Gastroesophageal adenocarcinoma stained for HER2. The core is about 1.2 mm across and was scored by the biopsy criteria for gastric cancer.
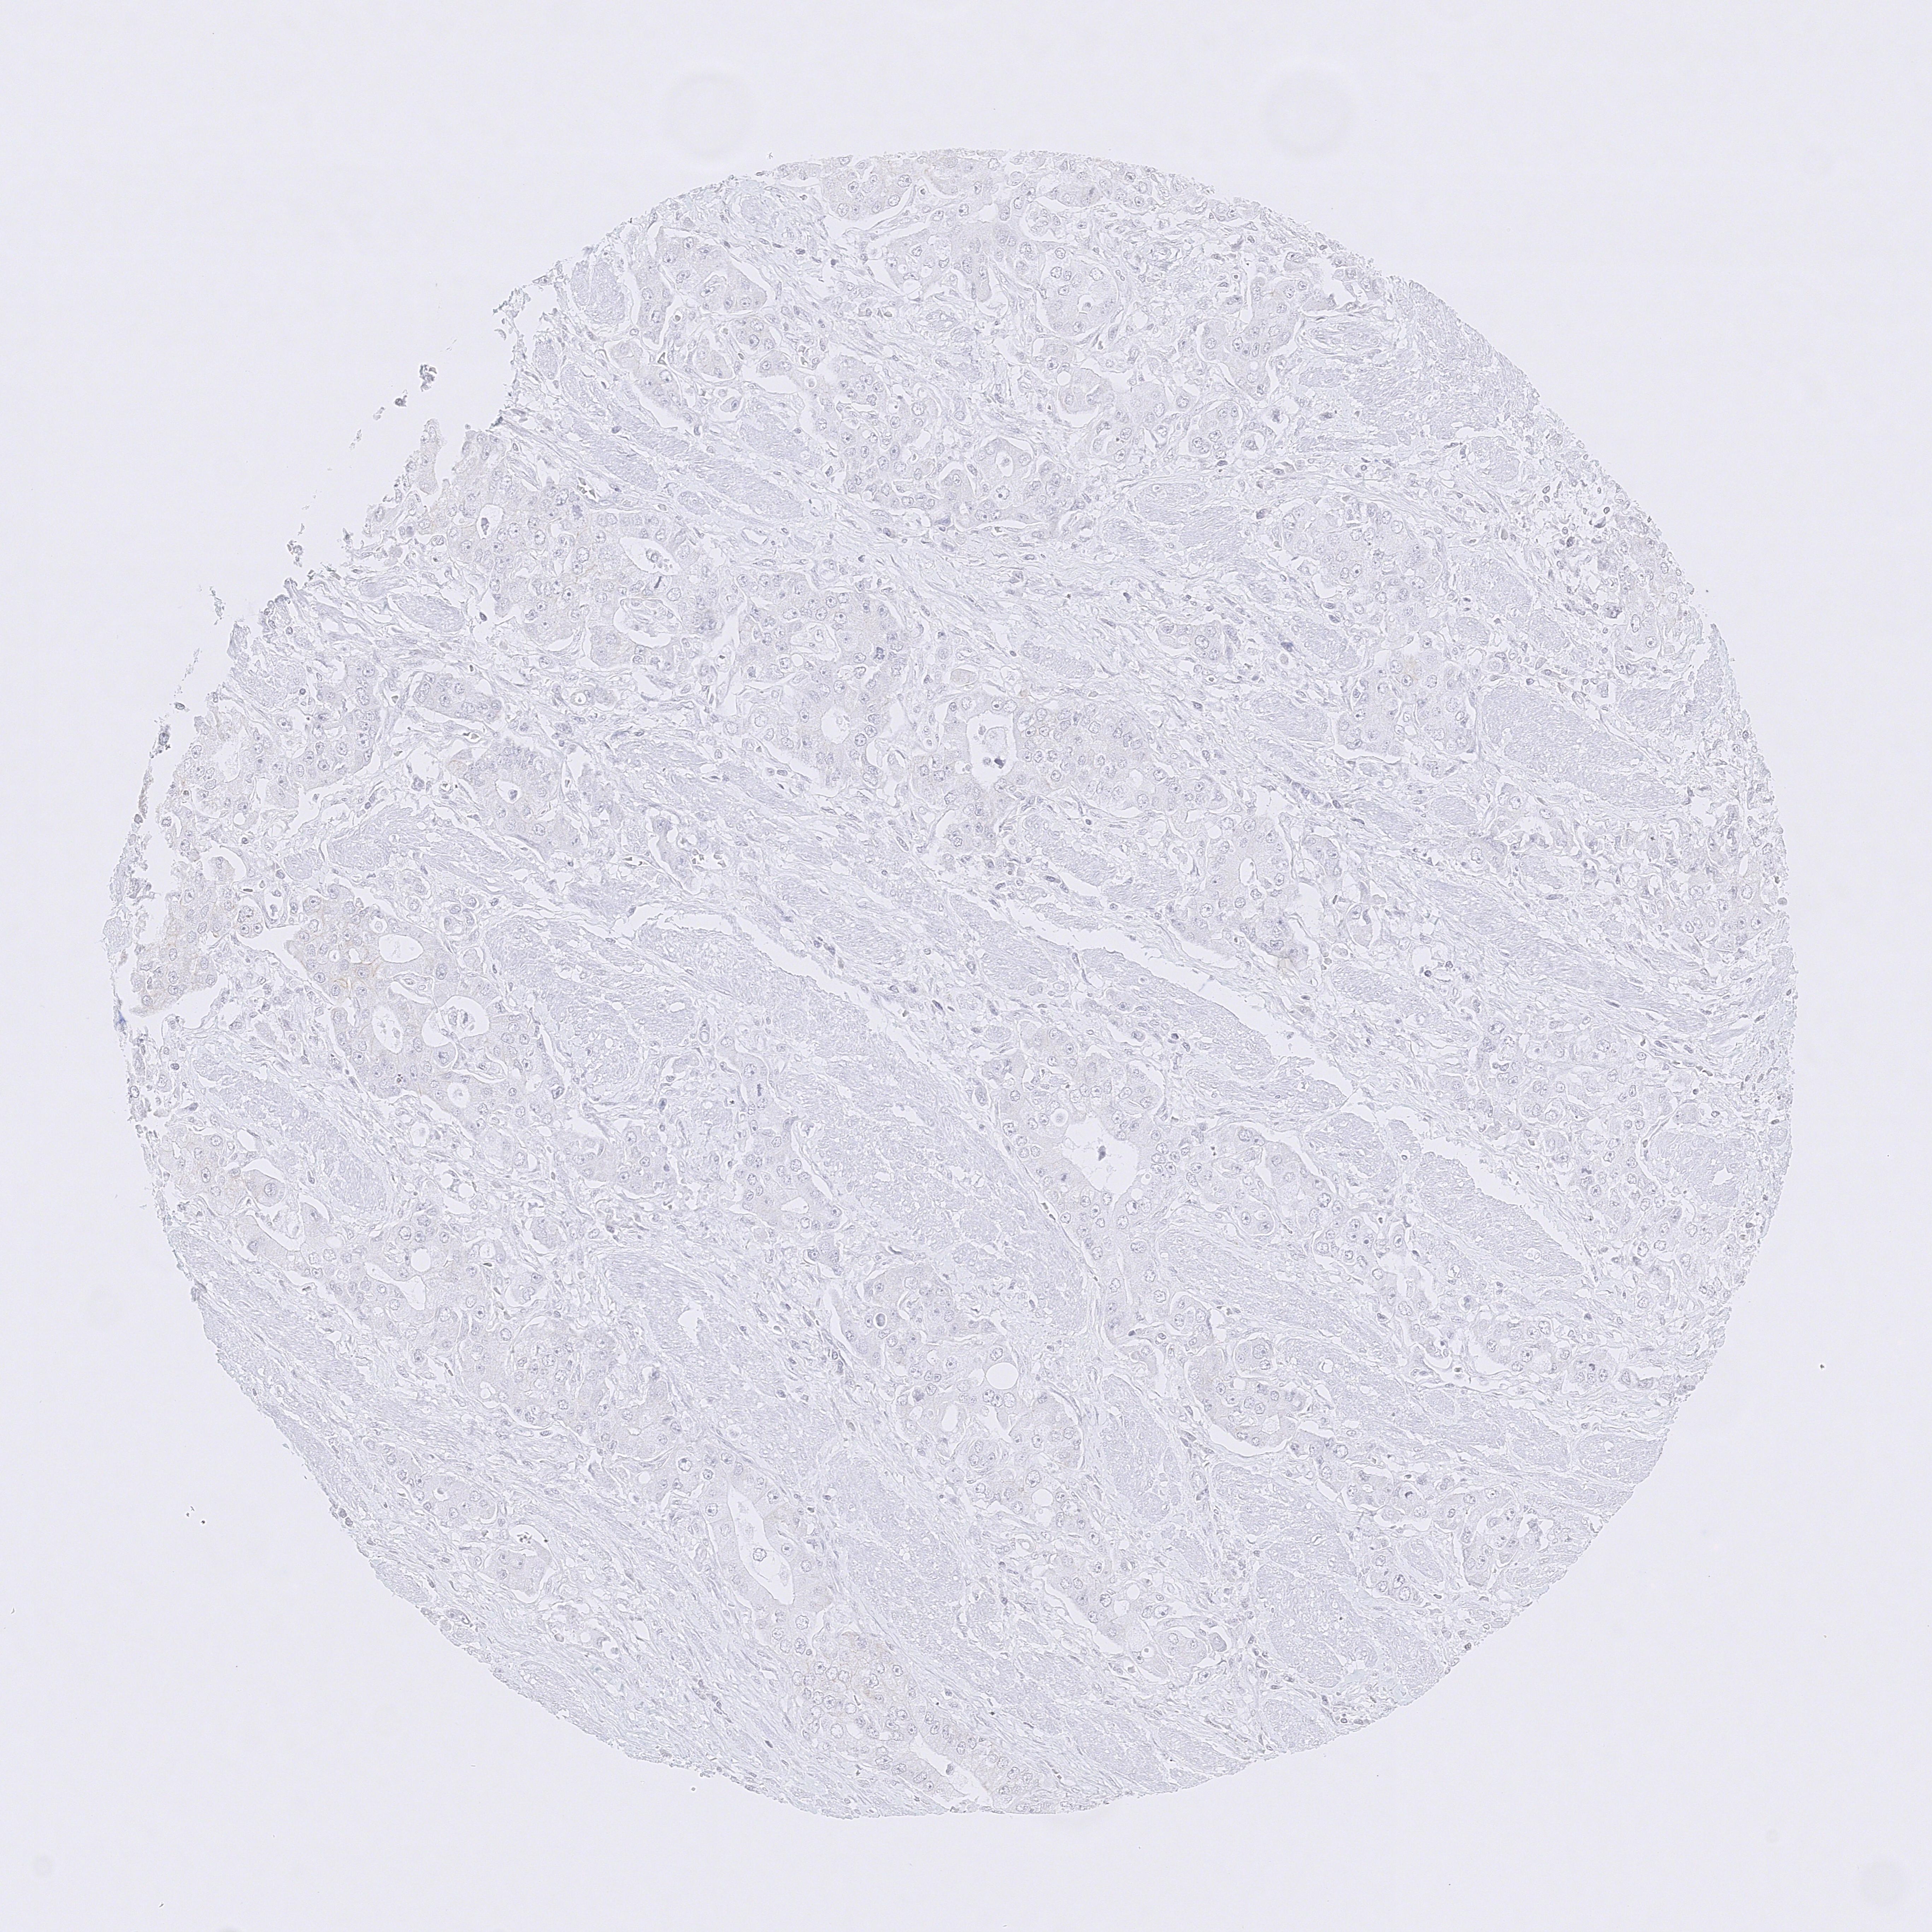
HER2 score: 0, negative. This score means no group of 5 or more tumor cells with membrane staining.